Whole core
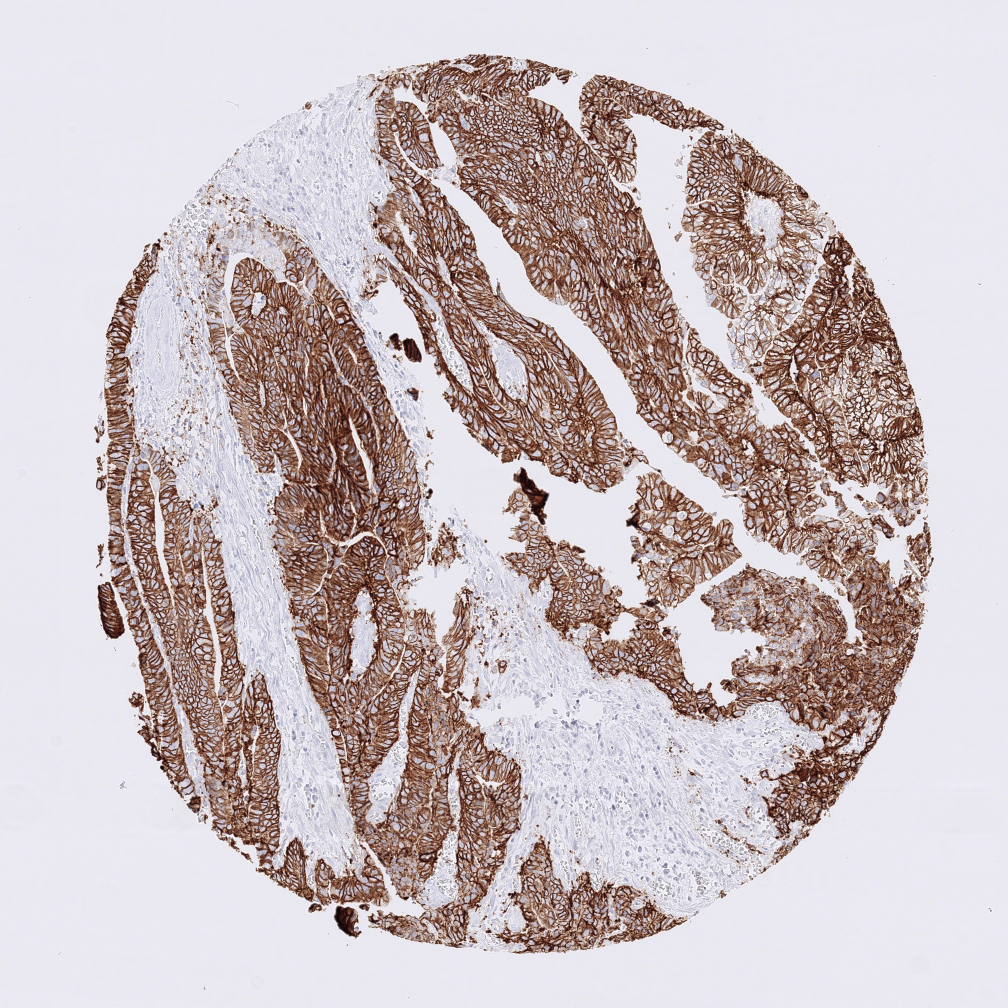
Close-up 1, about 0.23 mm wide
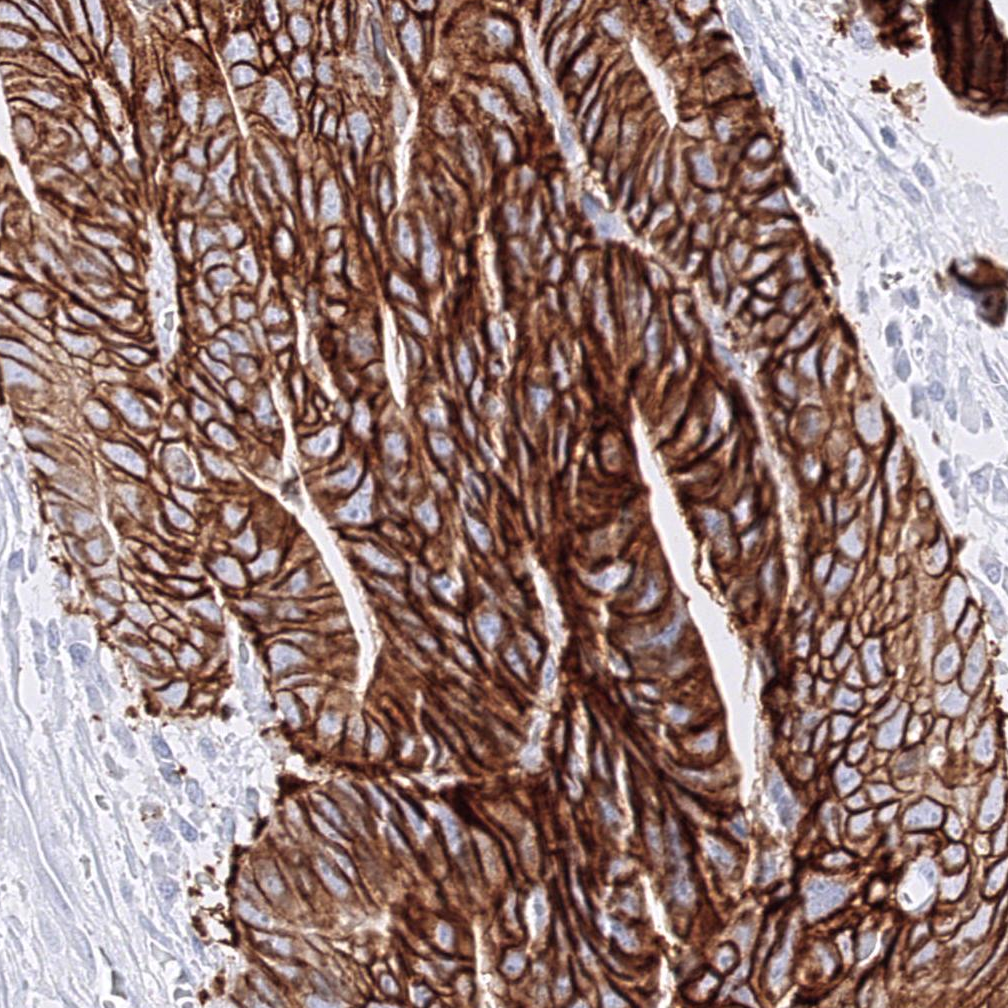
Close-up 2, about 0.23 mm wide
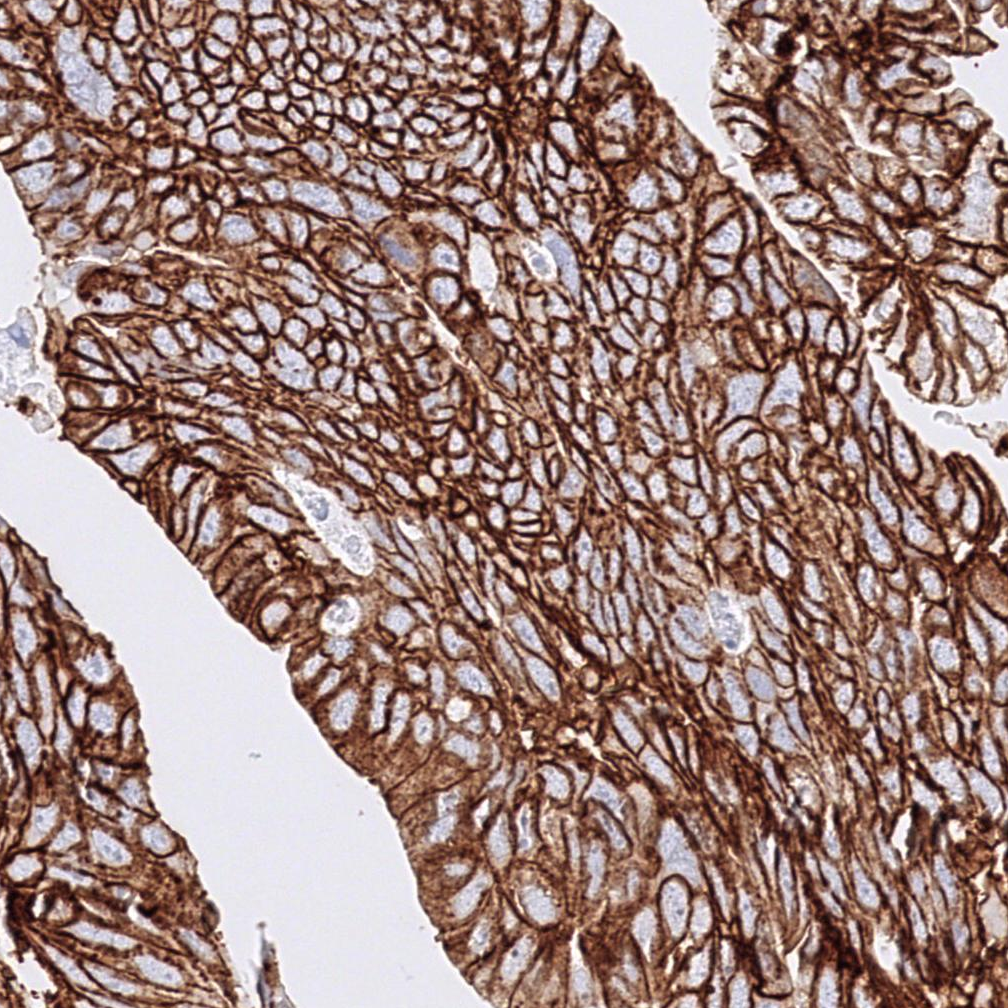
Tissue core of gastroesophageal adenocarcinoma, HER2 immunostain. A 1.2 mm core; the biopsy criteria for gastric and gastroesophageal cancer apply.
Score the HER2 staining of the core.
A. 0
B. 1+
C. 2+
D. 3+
D. 3+